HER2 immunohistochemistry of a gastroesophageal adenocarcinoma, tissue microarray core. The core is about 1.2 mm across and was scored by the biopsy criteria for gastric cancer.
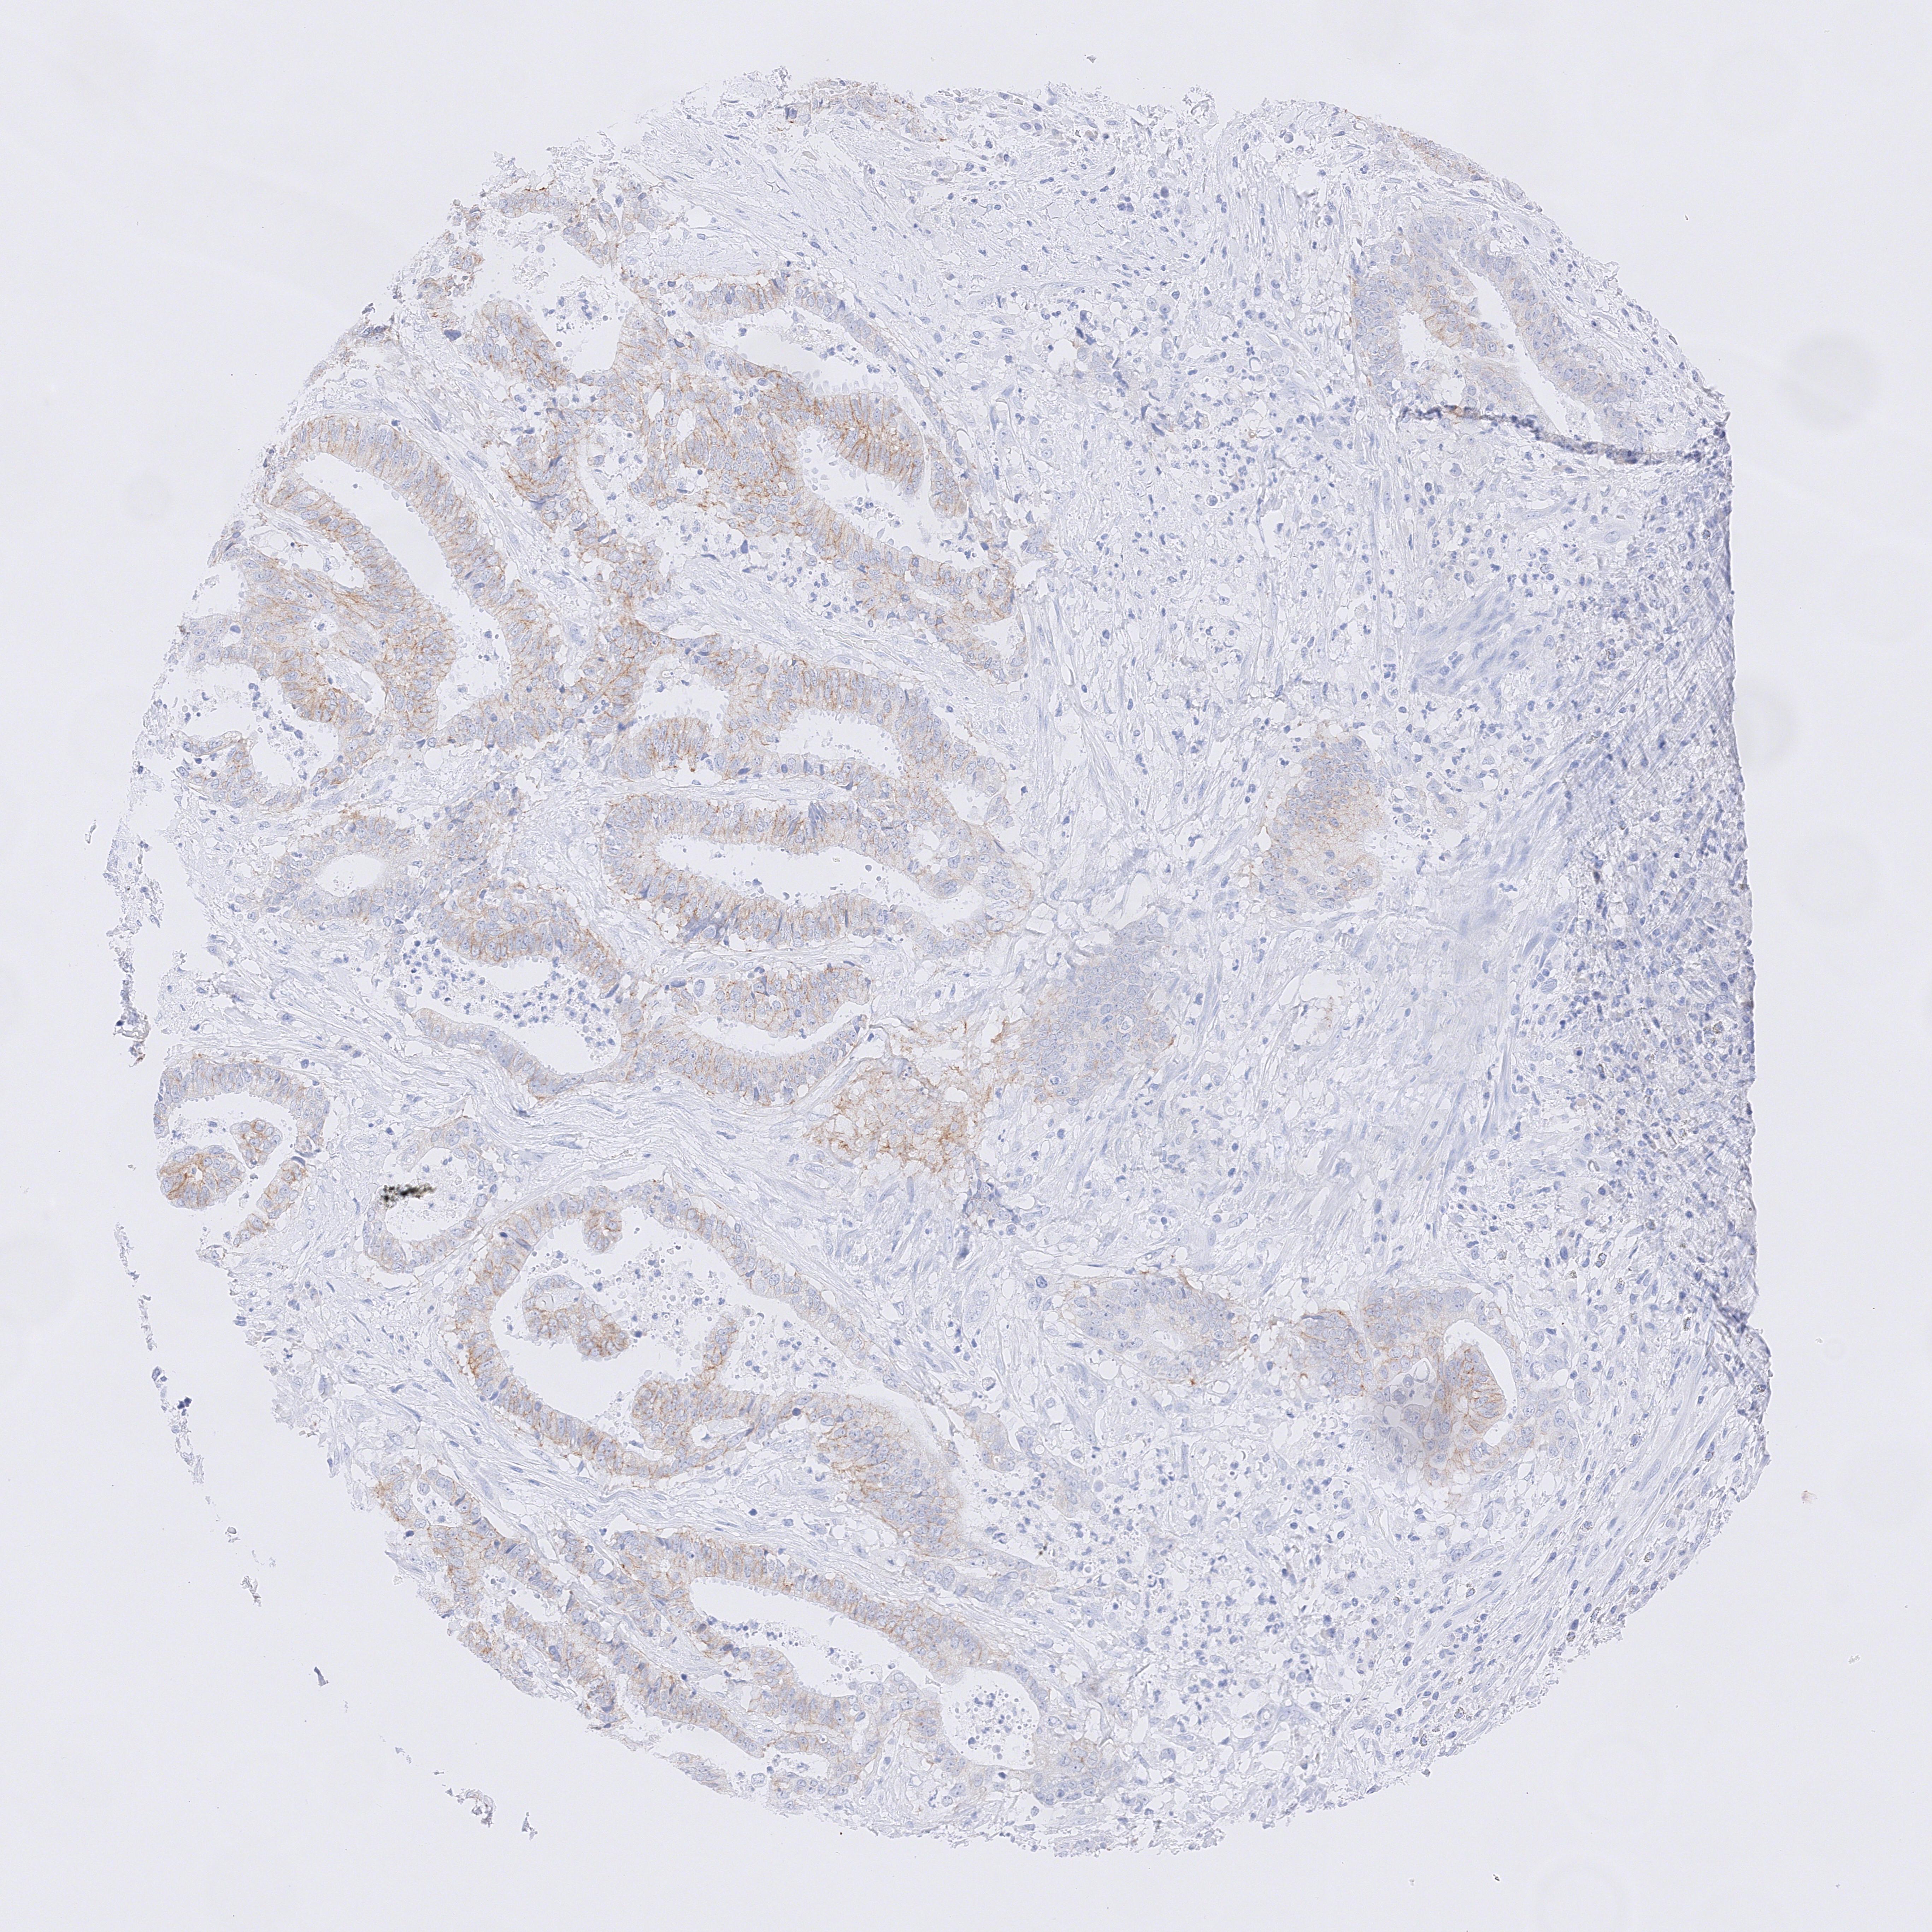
HER2 status: negative